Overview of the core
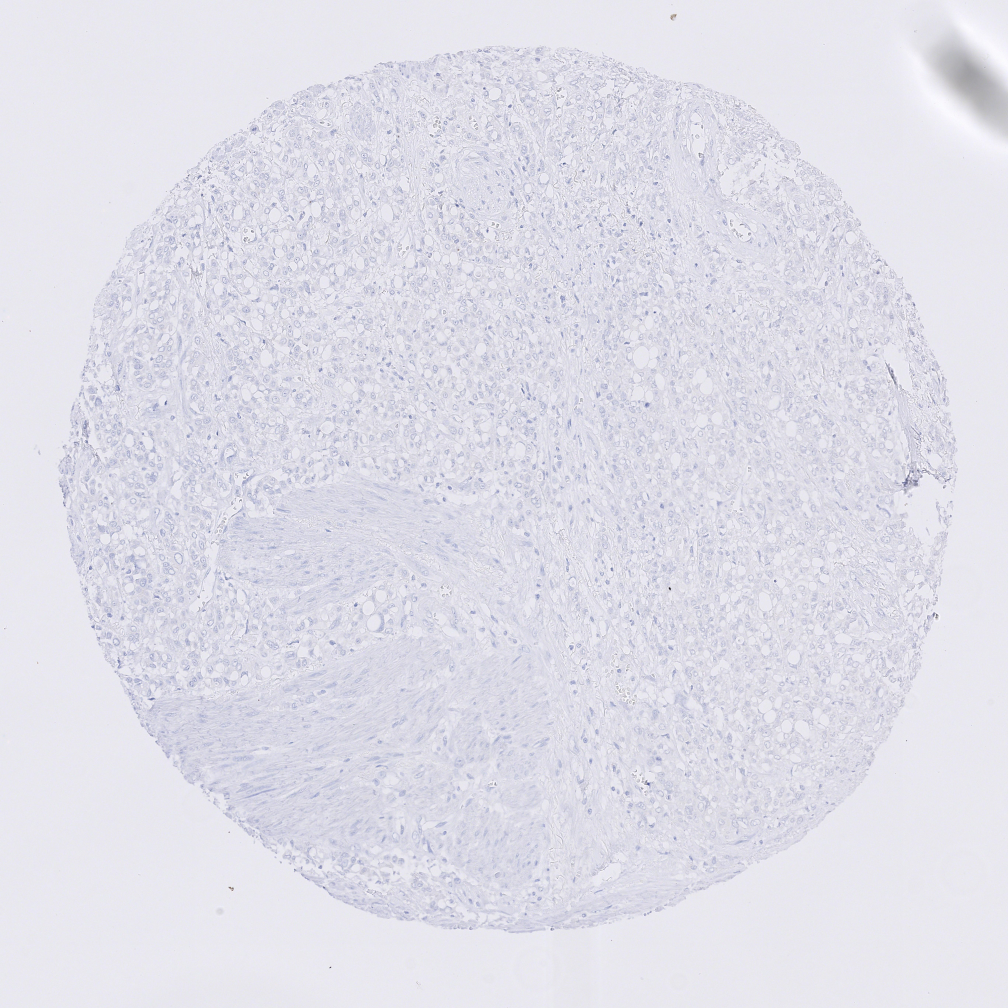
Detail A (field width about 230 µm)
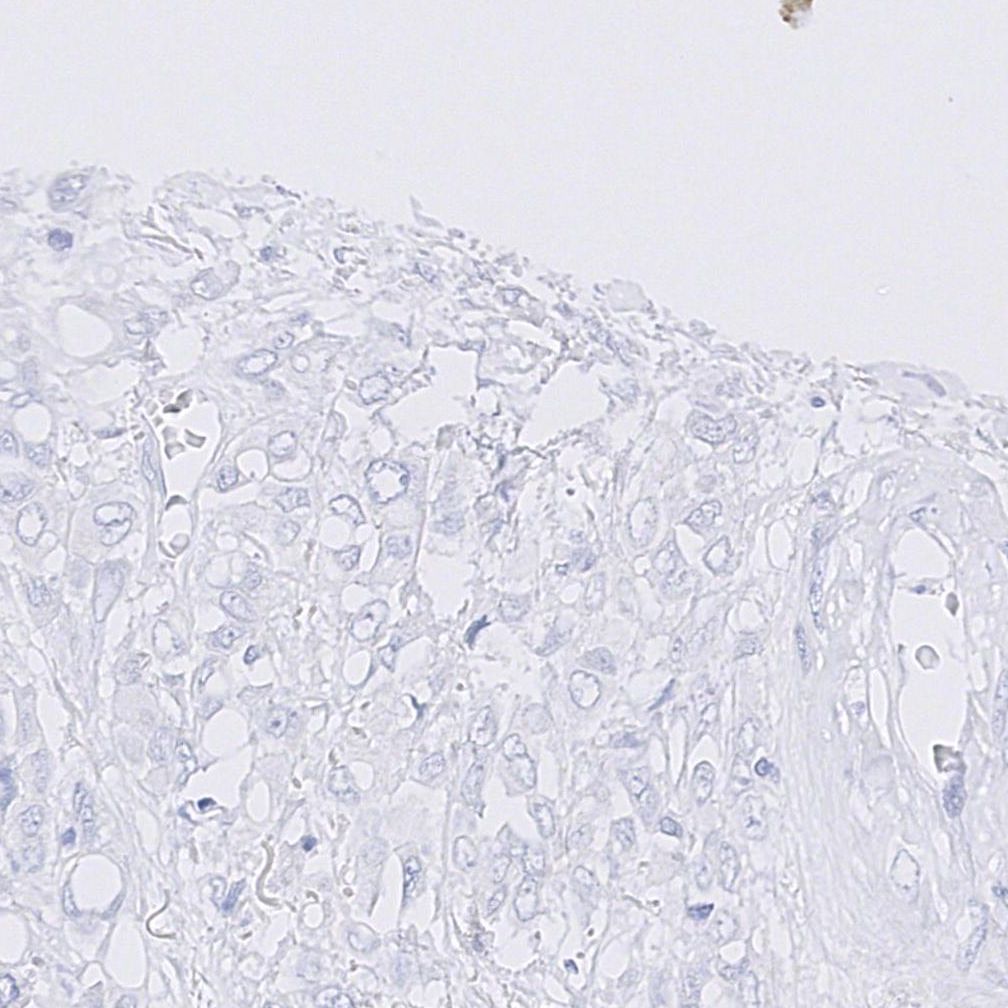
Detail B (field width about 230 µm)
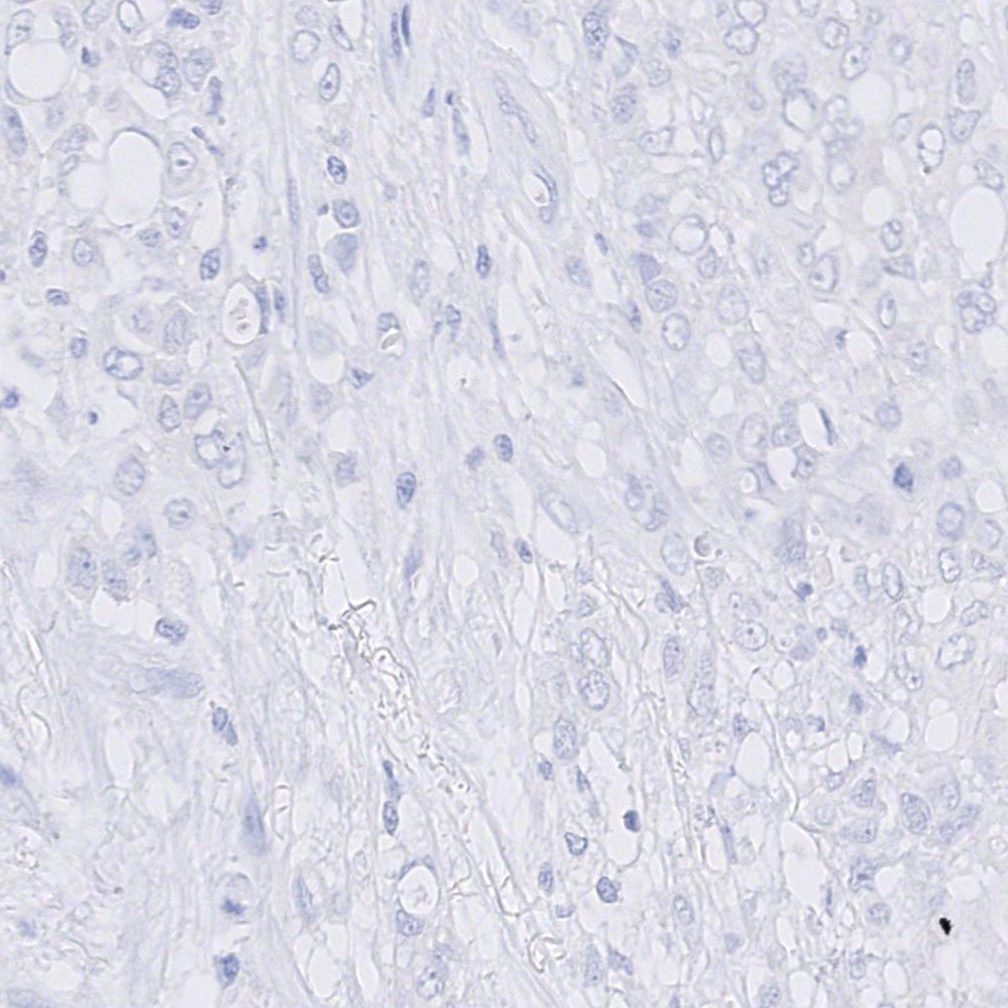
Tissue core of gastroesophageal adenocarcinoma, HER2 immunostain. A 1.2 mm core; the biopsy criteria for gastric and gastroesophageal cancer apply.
IHC score 0, negative.